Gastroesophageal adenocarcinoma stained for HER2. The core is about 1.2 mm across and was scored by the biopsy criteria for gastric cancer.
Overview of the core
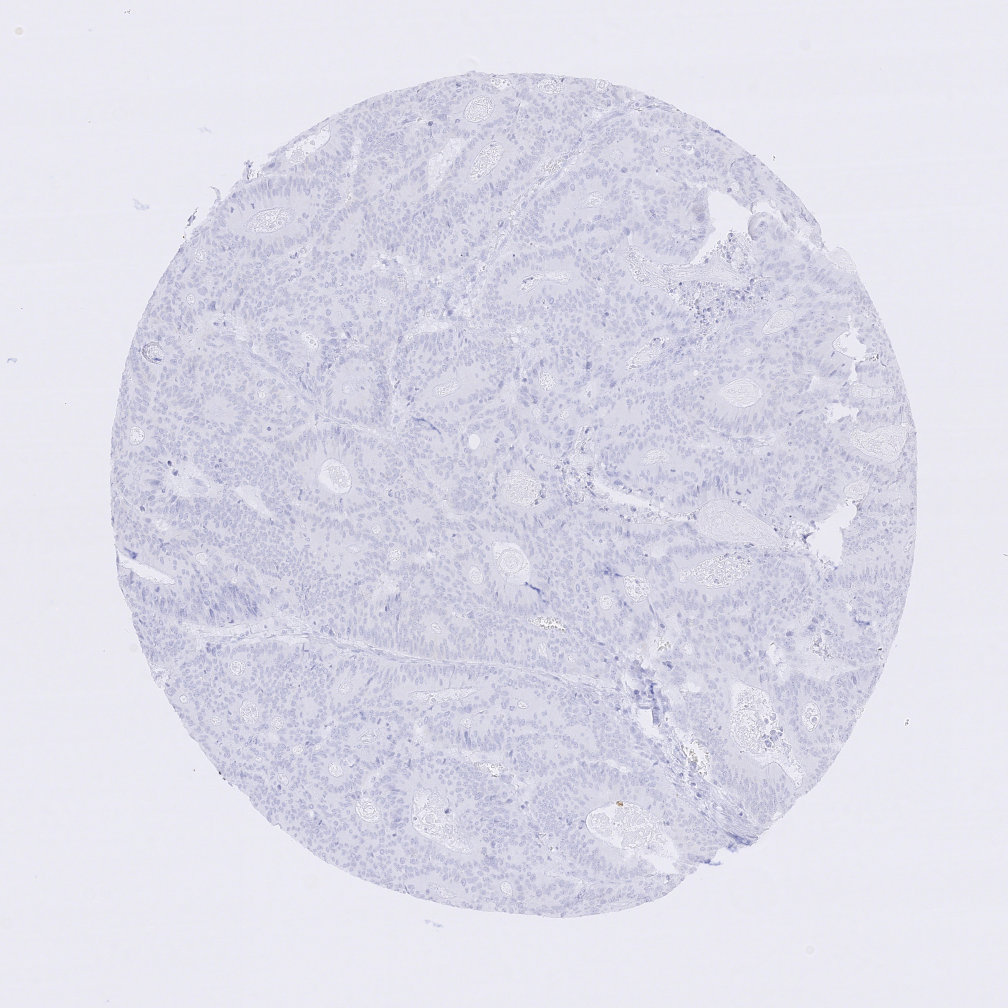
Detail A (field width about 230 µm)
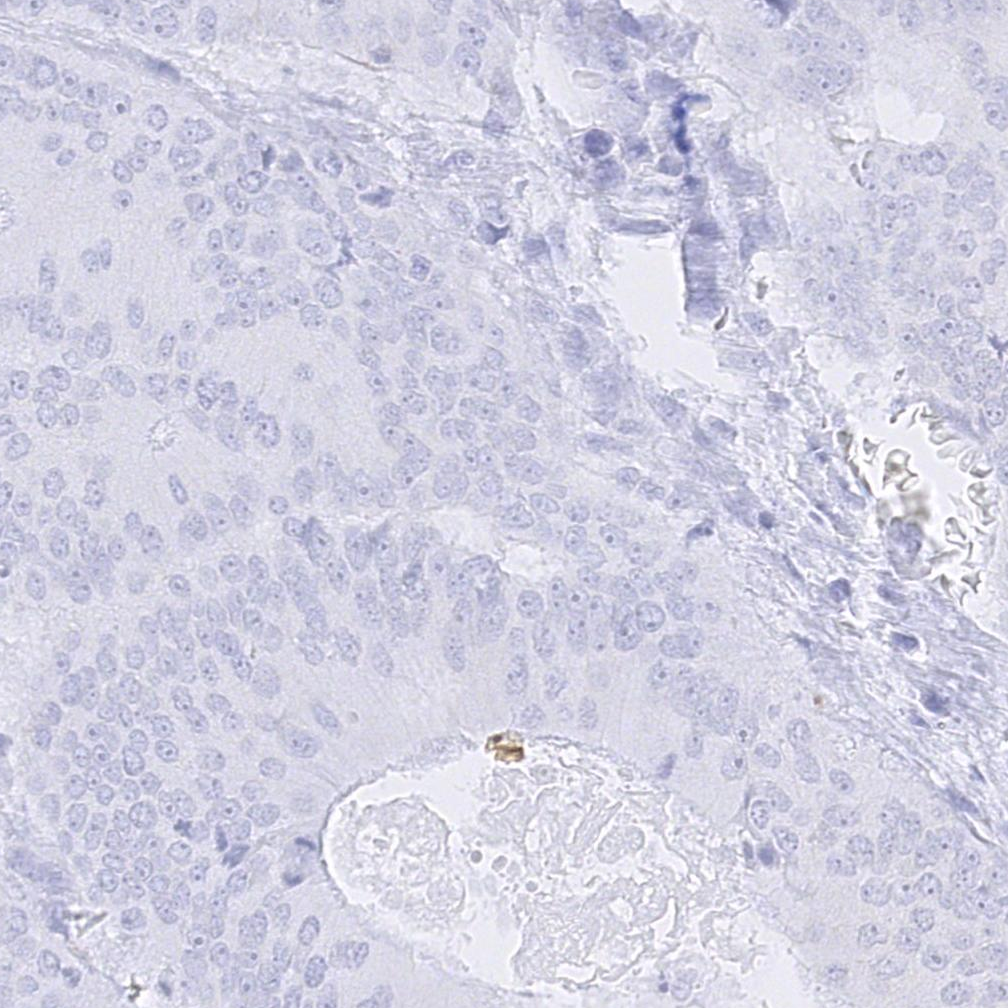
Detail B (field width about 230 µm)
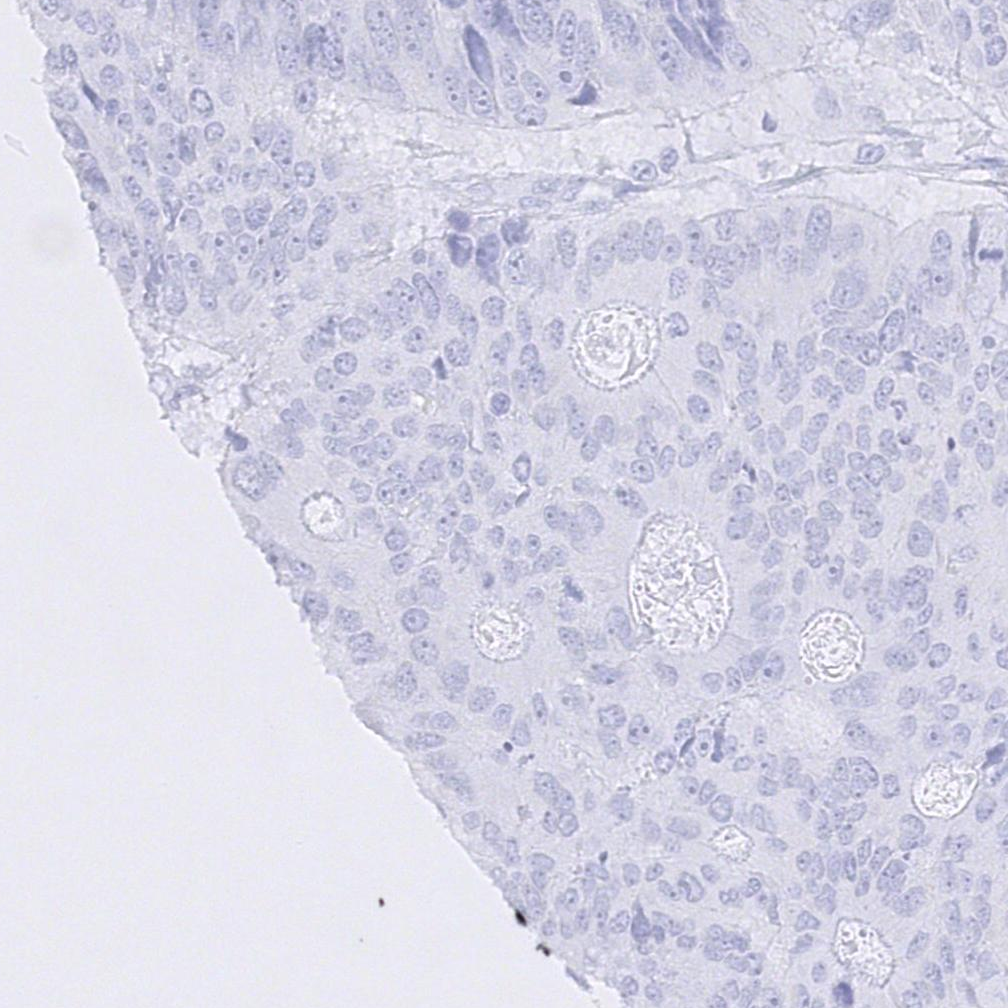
IHC score 0, defined as no group of 5 or more tumor cells with membrane staining. The result is negative.